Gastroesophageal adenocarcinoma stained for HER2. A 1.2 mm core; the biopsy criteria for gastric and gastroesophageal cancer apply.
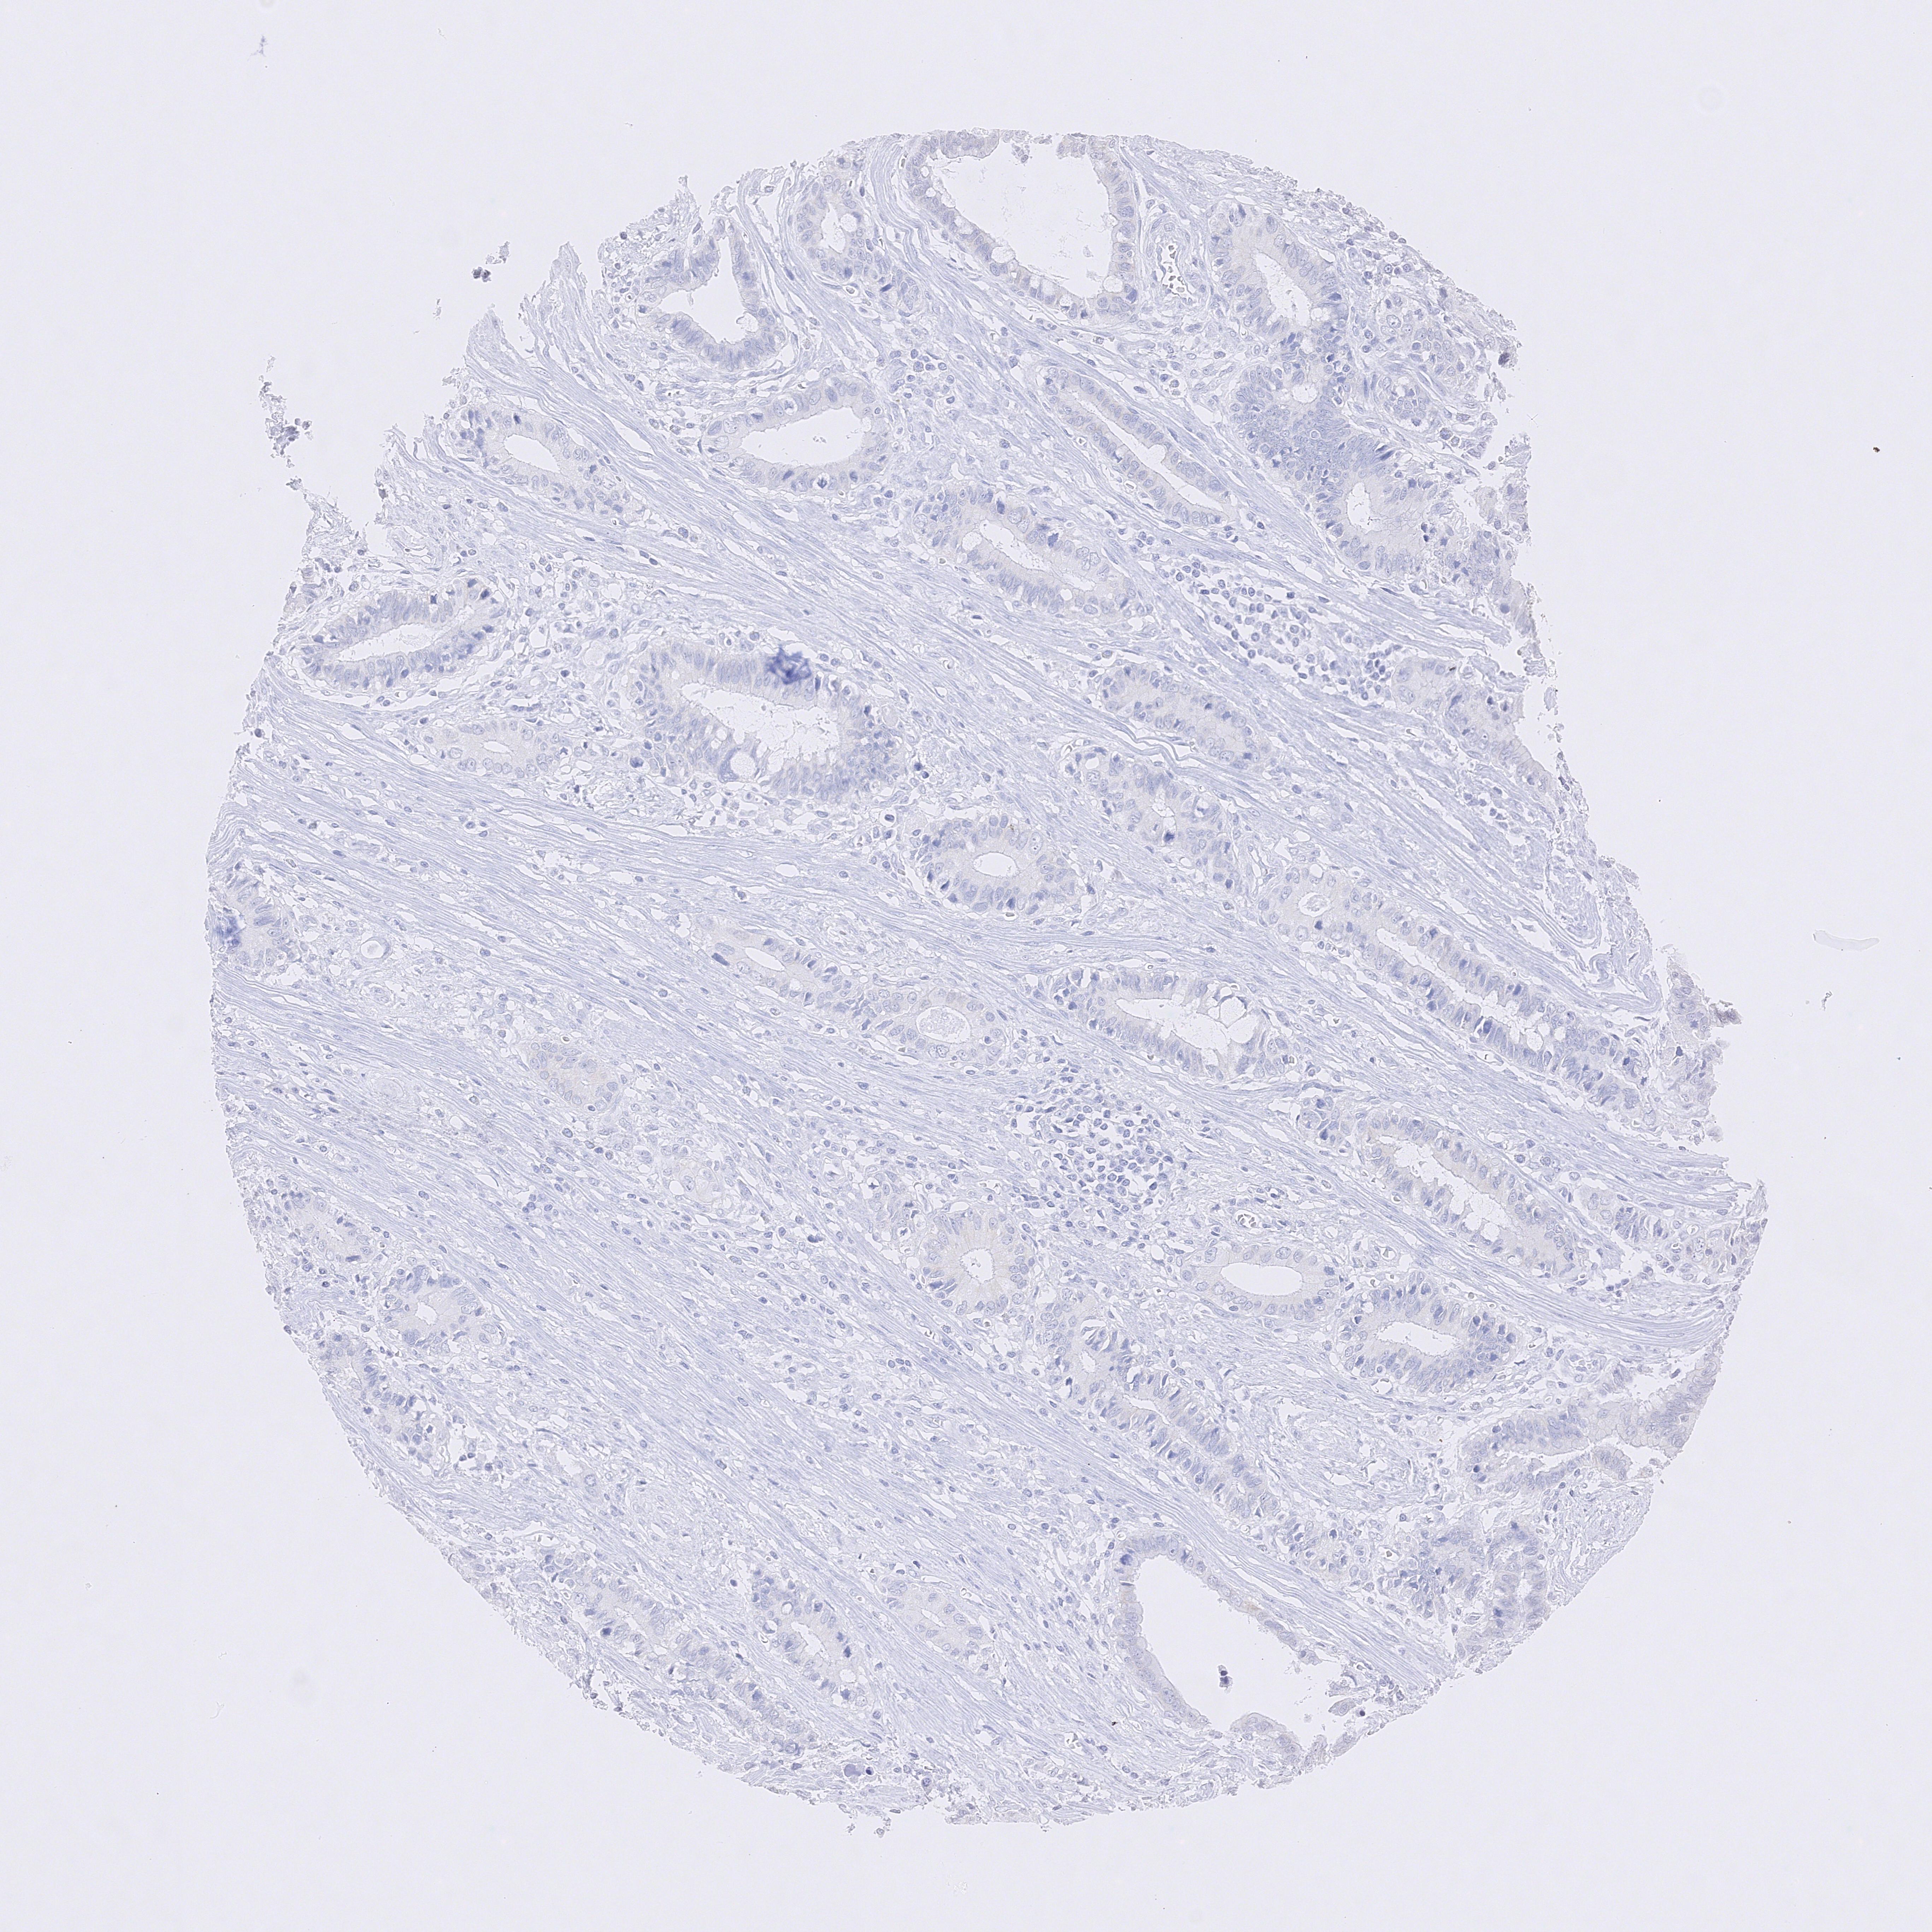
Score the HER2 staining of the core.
Negative for HER2 by immunohistochemistry (score 0).